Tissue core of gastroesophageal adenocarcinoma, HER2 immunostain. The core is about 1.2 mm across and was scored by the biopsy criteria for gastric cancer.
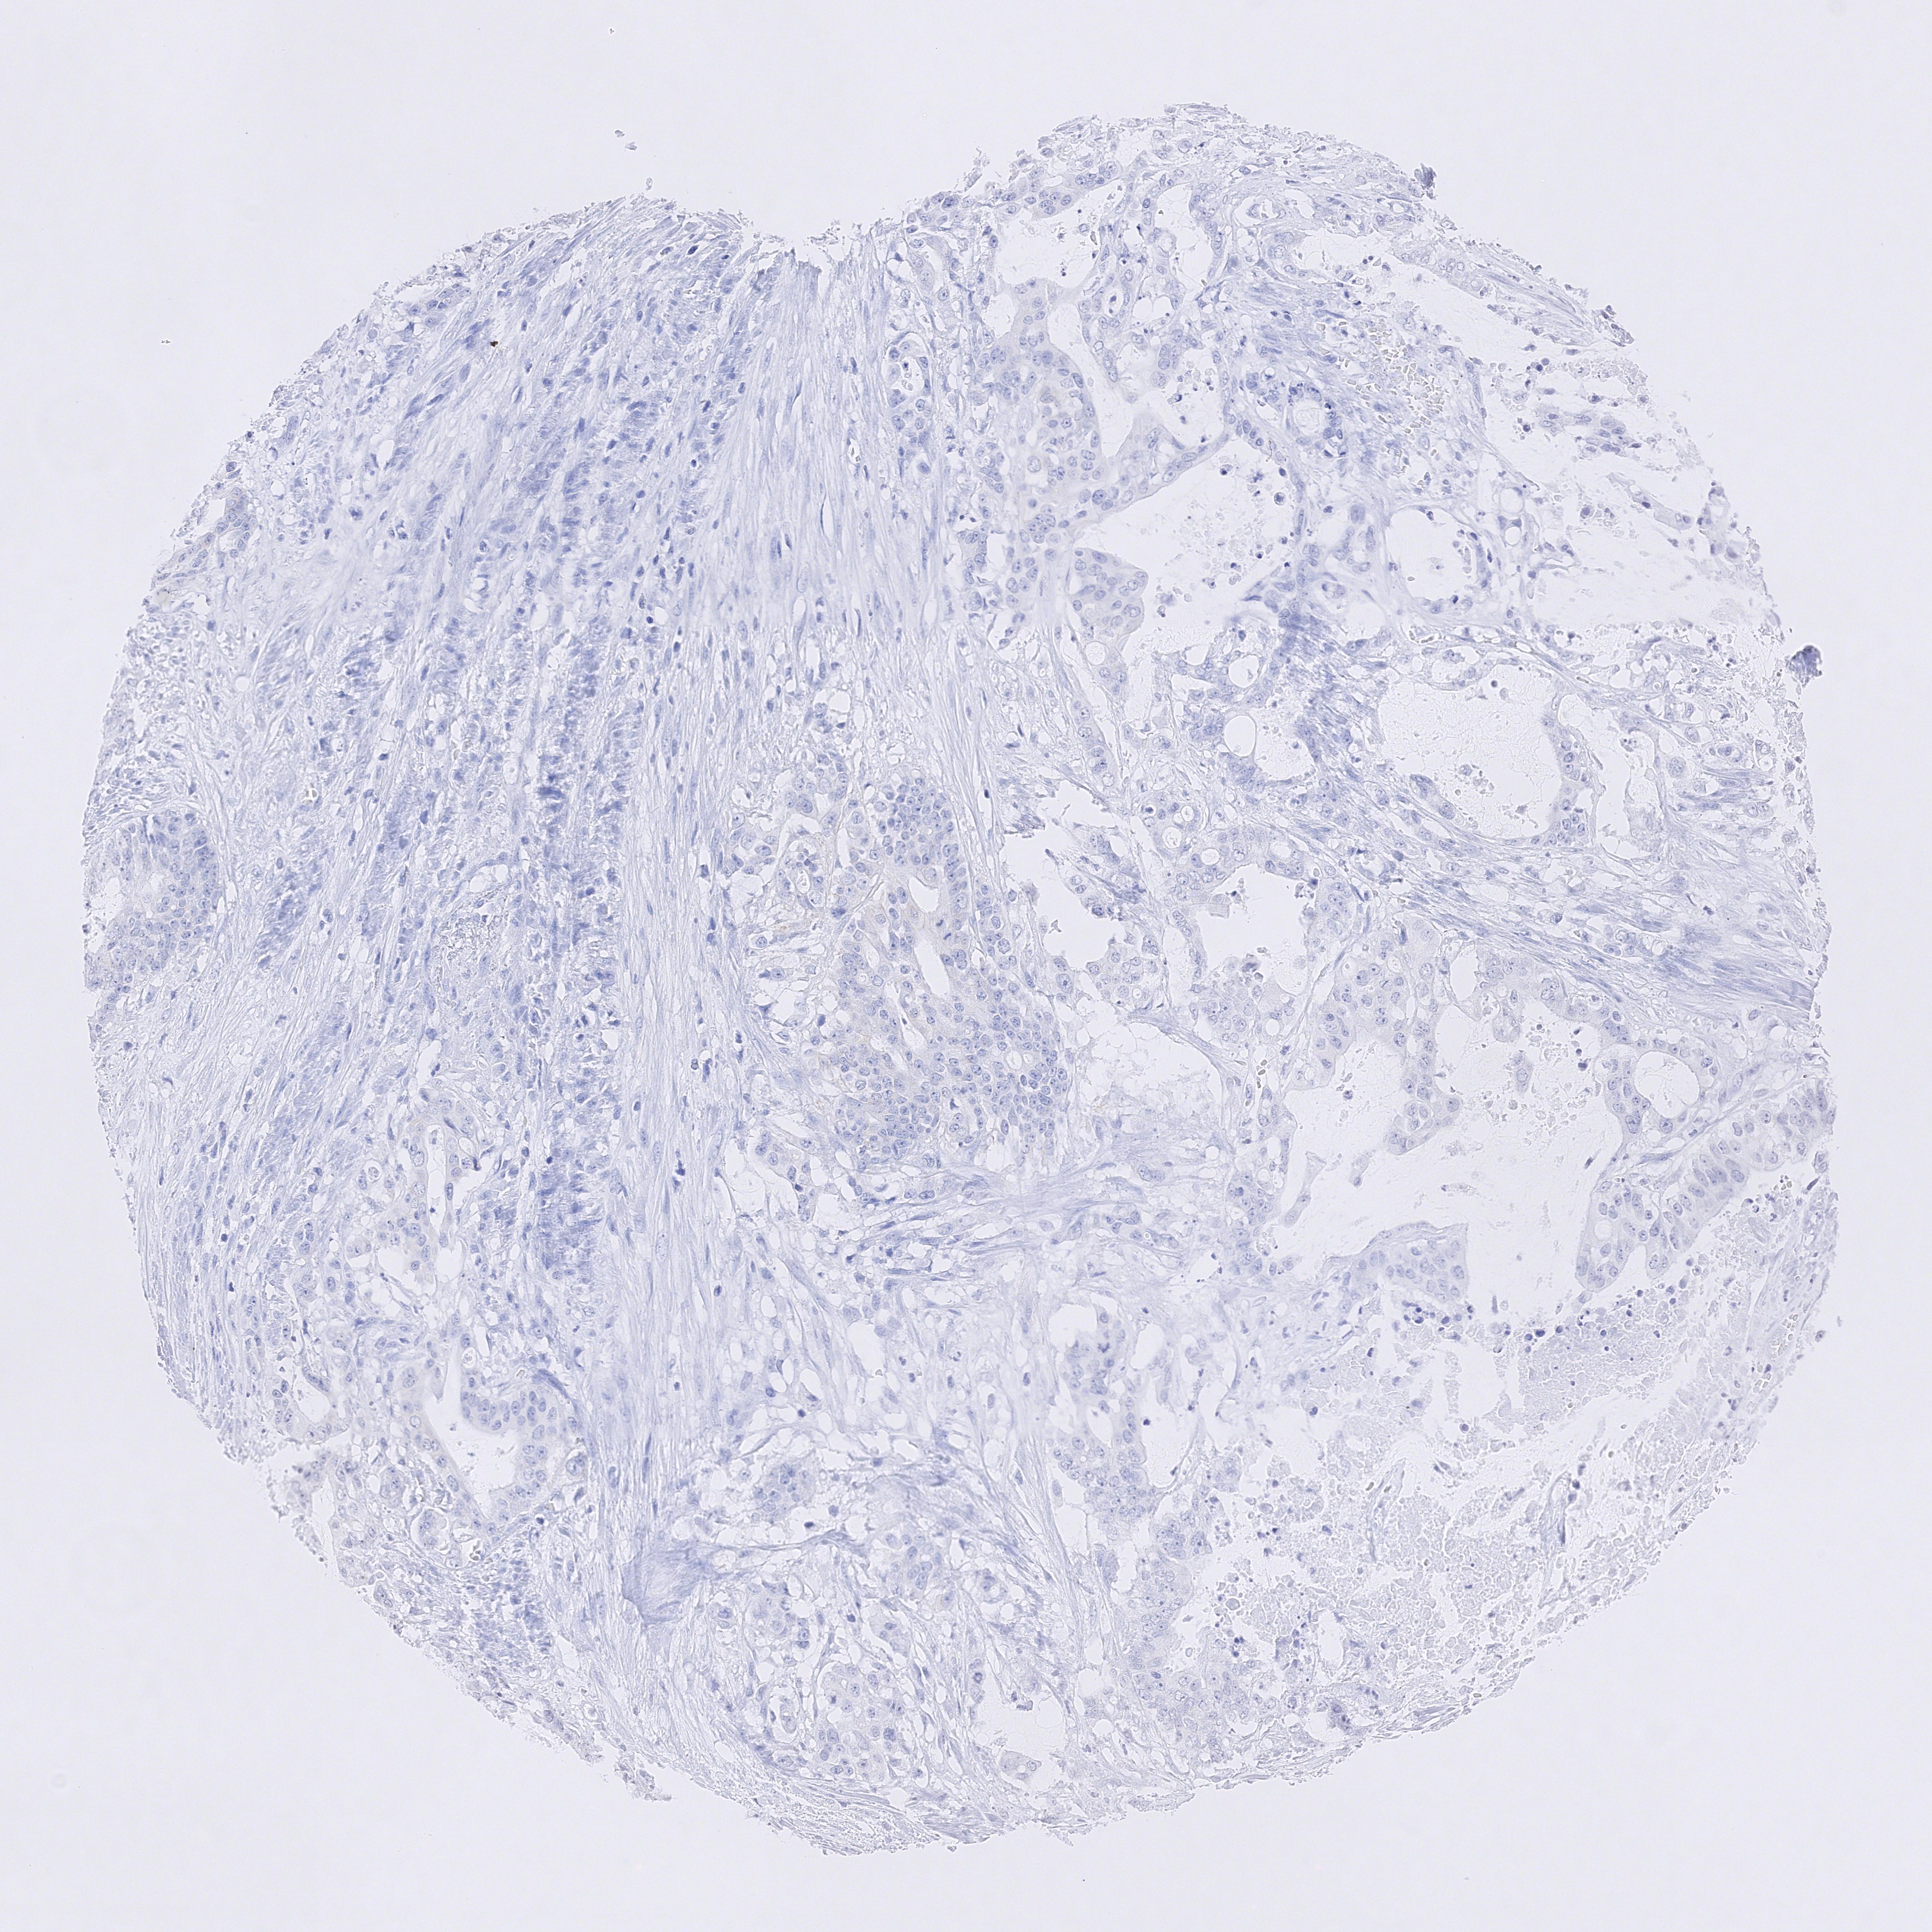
IHC score 0, negative.